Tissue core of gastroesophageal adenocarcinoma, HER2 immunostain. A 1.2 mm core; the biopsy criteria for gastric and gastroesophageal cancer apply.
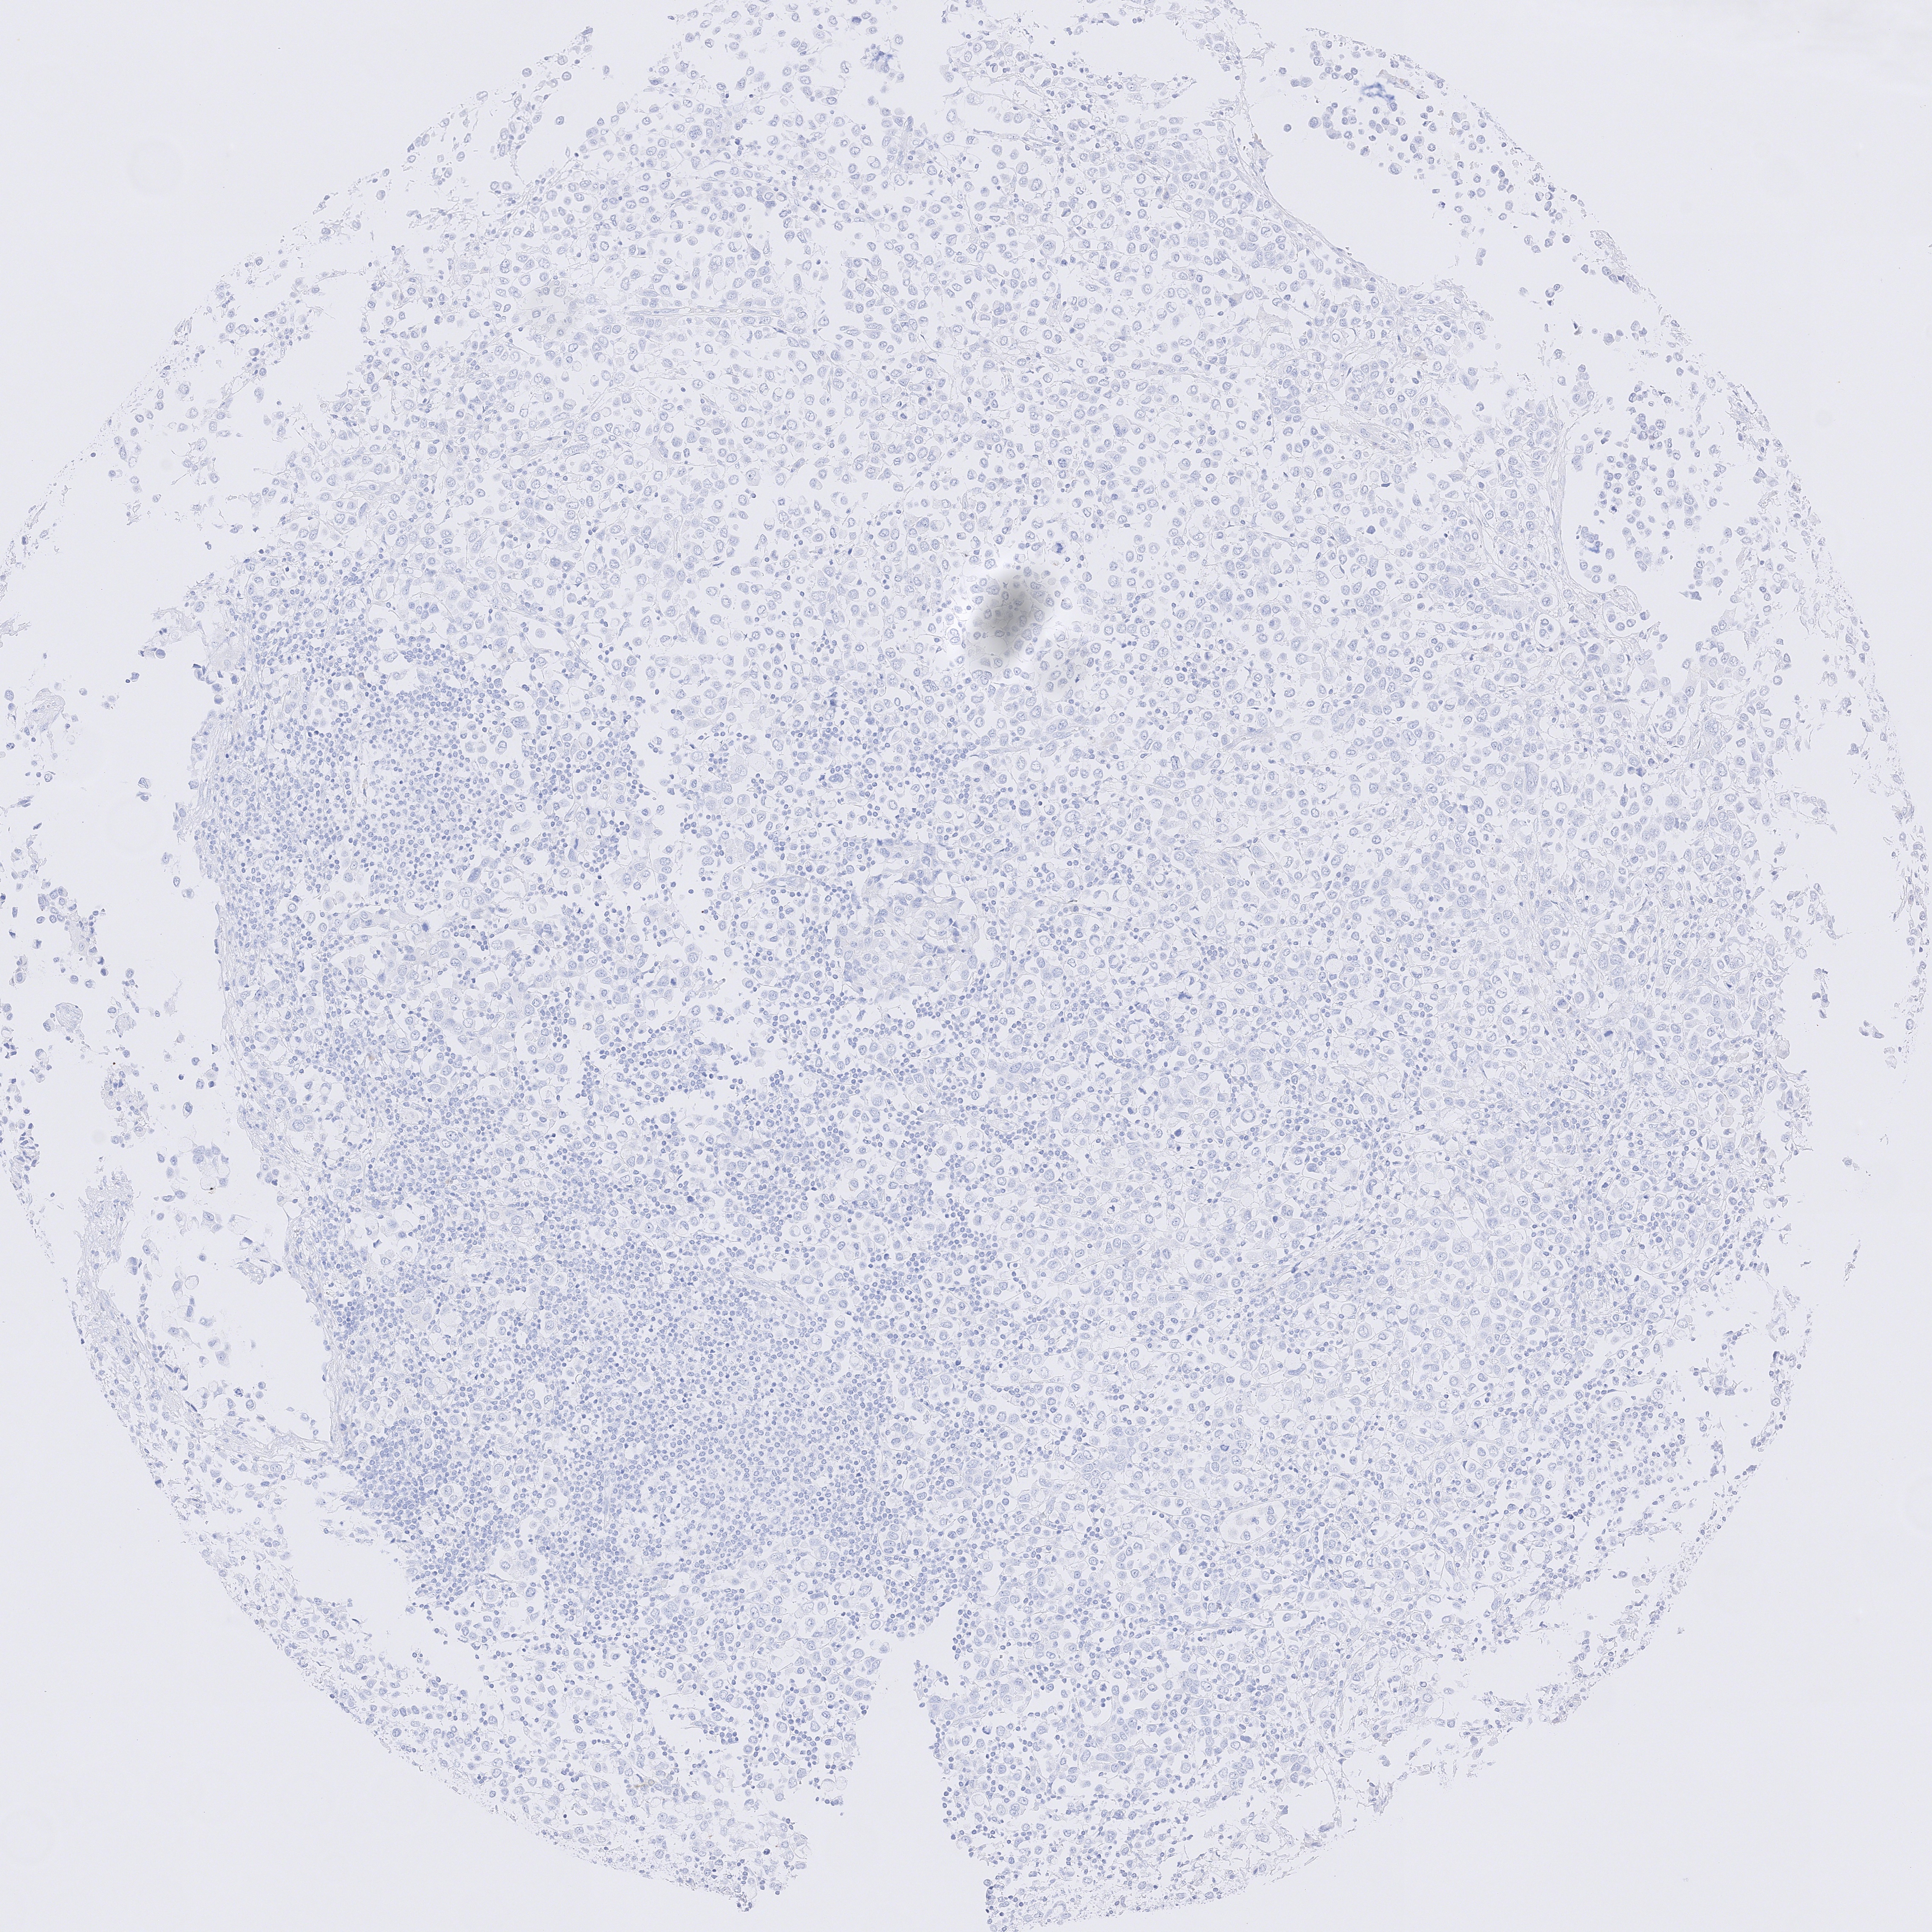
HER2 status: negative